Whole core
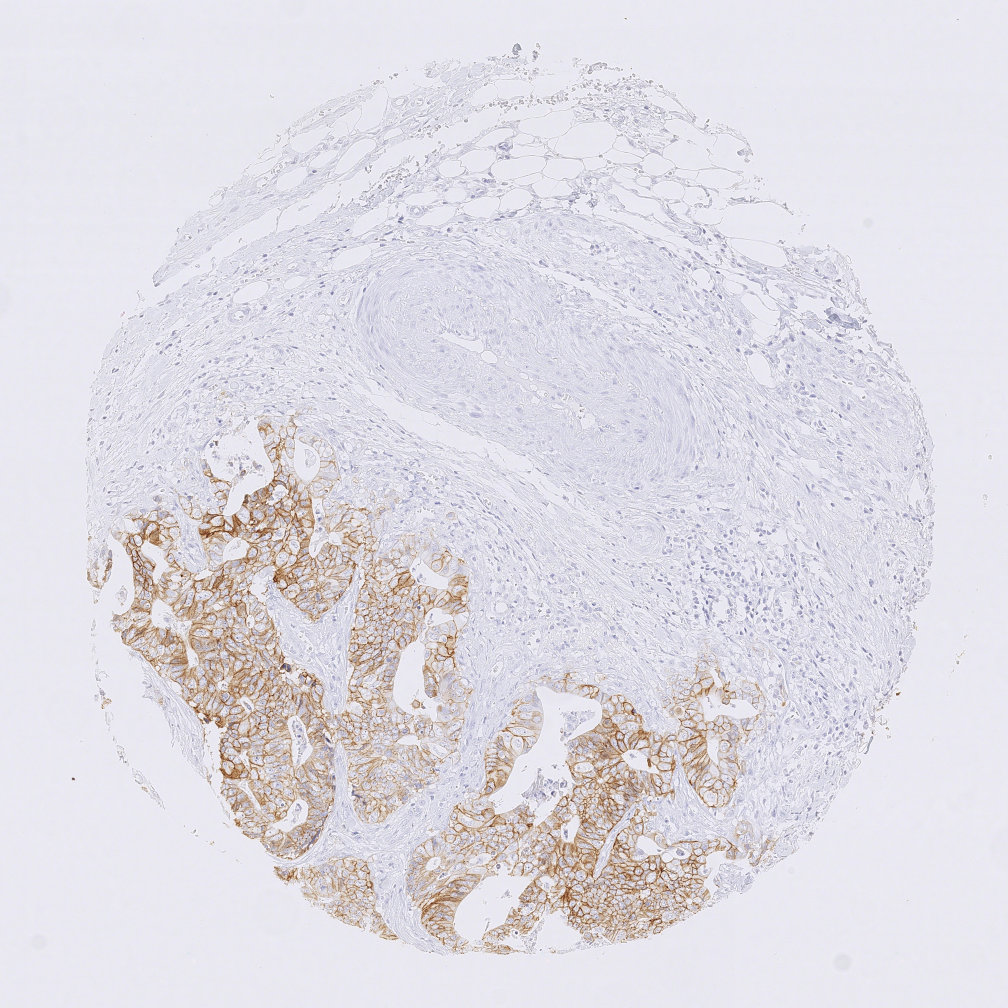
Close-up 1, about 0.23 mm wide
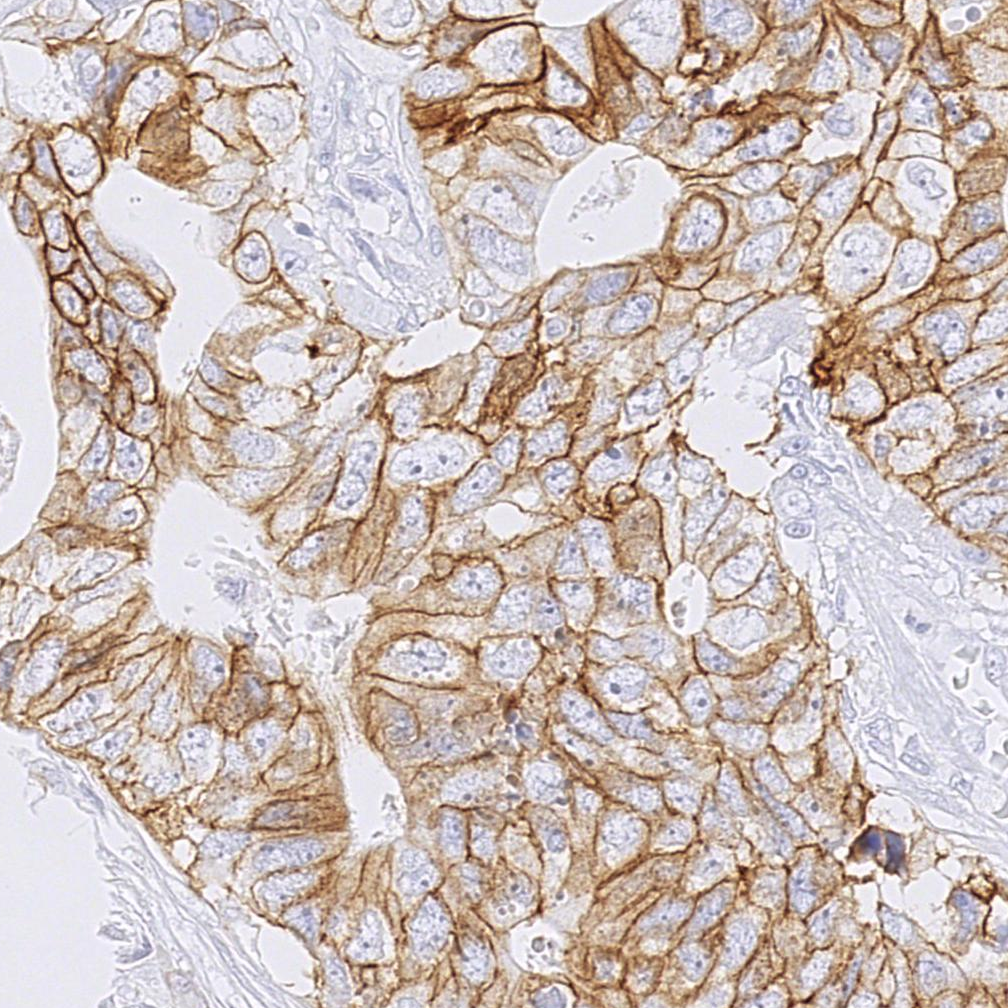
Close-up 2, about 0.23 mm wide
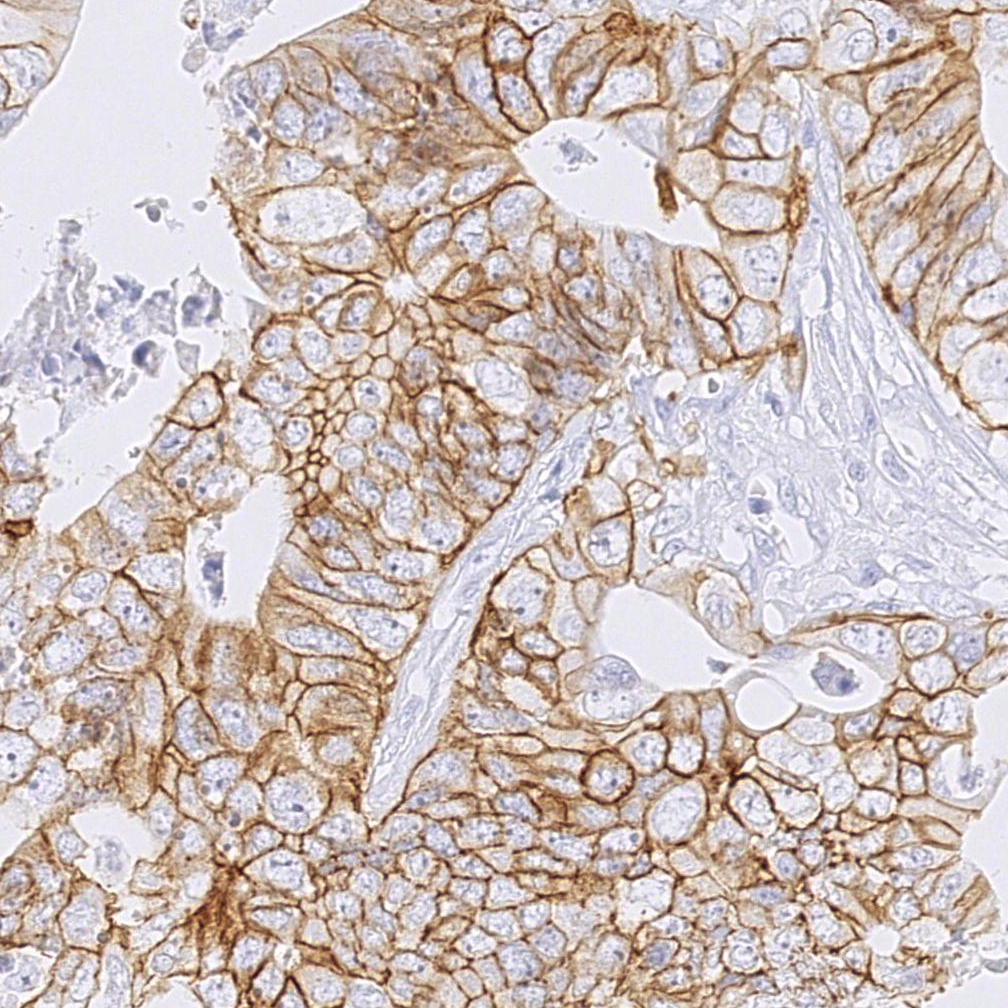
HER2 immunohistochemistry of a gastroesophageal adenocarcinoma, tissue microarray core.
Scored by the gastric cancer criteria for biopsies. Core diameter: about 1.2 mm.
HER2 score: 3+
Interpretation: positive